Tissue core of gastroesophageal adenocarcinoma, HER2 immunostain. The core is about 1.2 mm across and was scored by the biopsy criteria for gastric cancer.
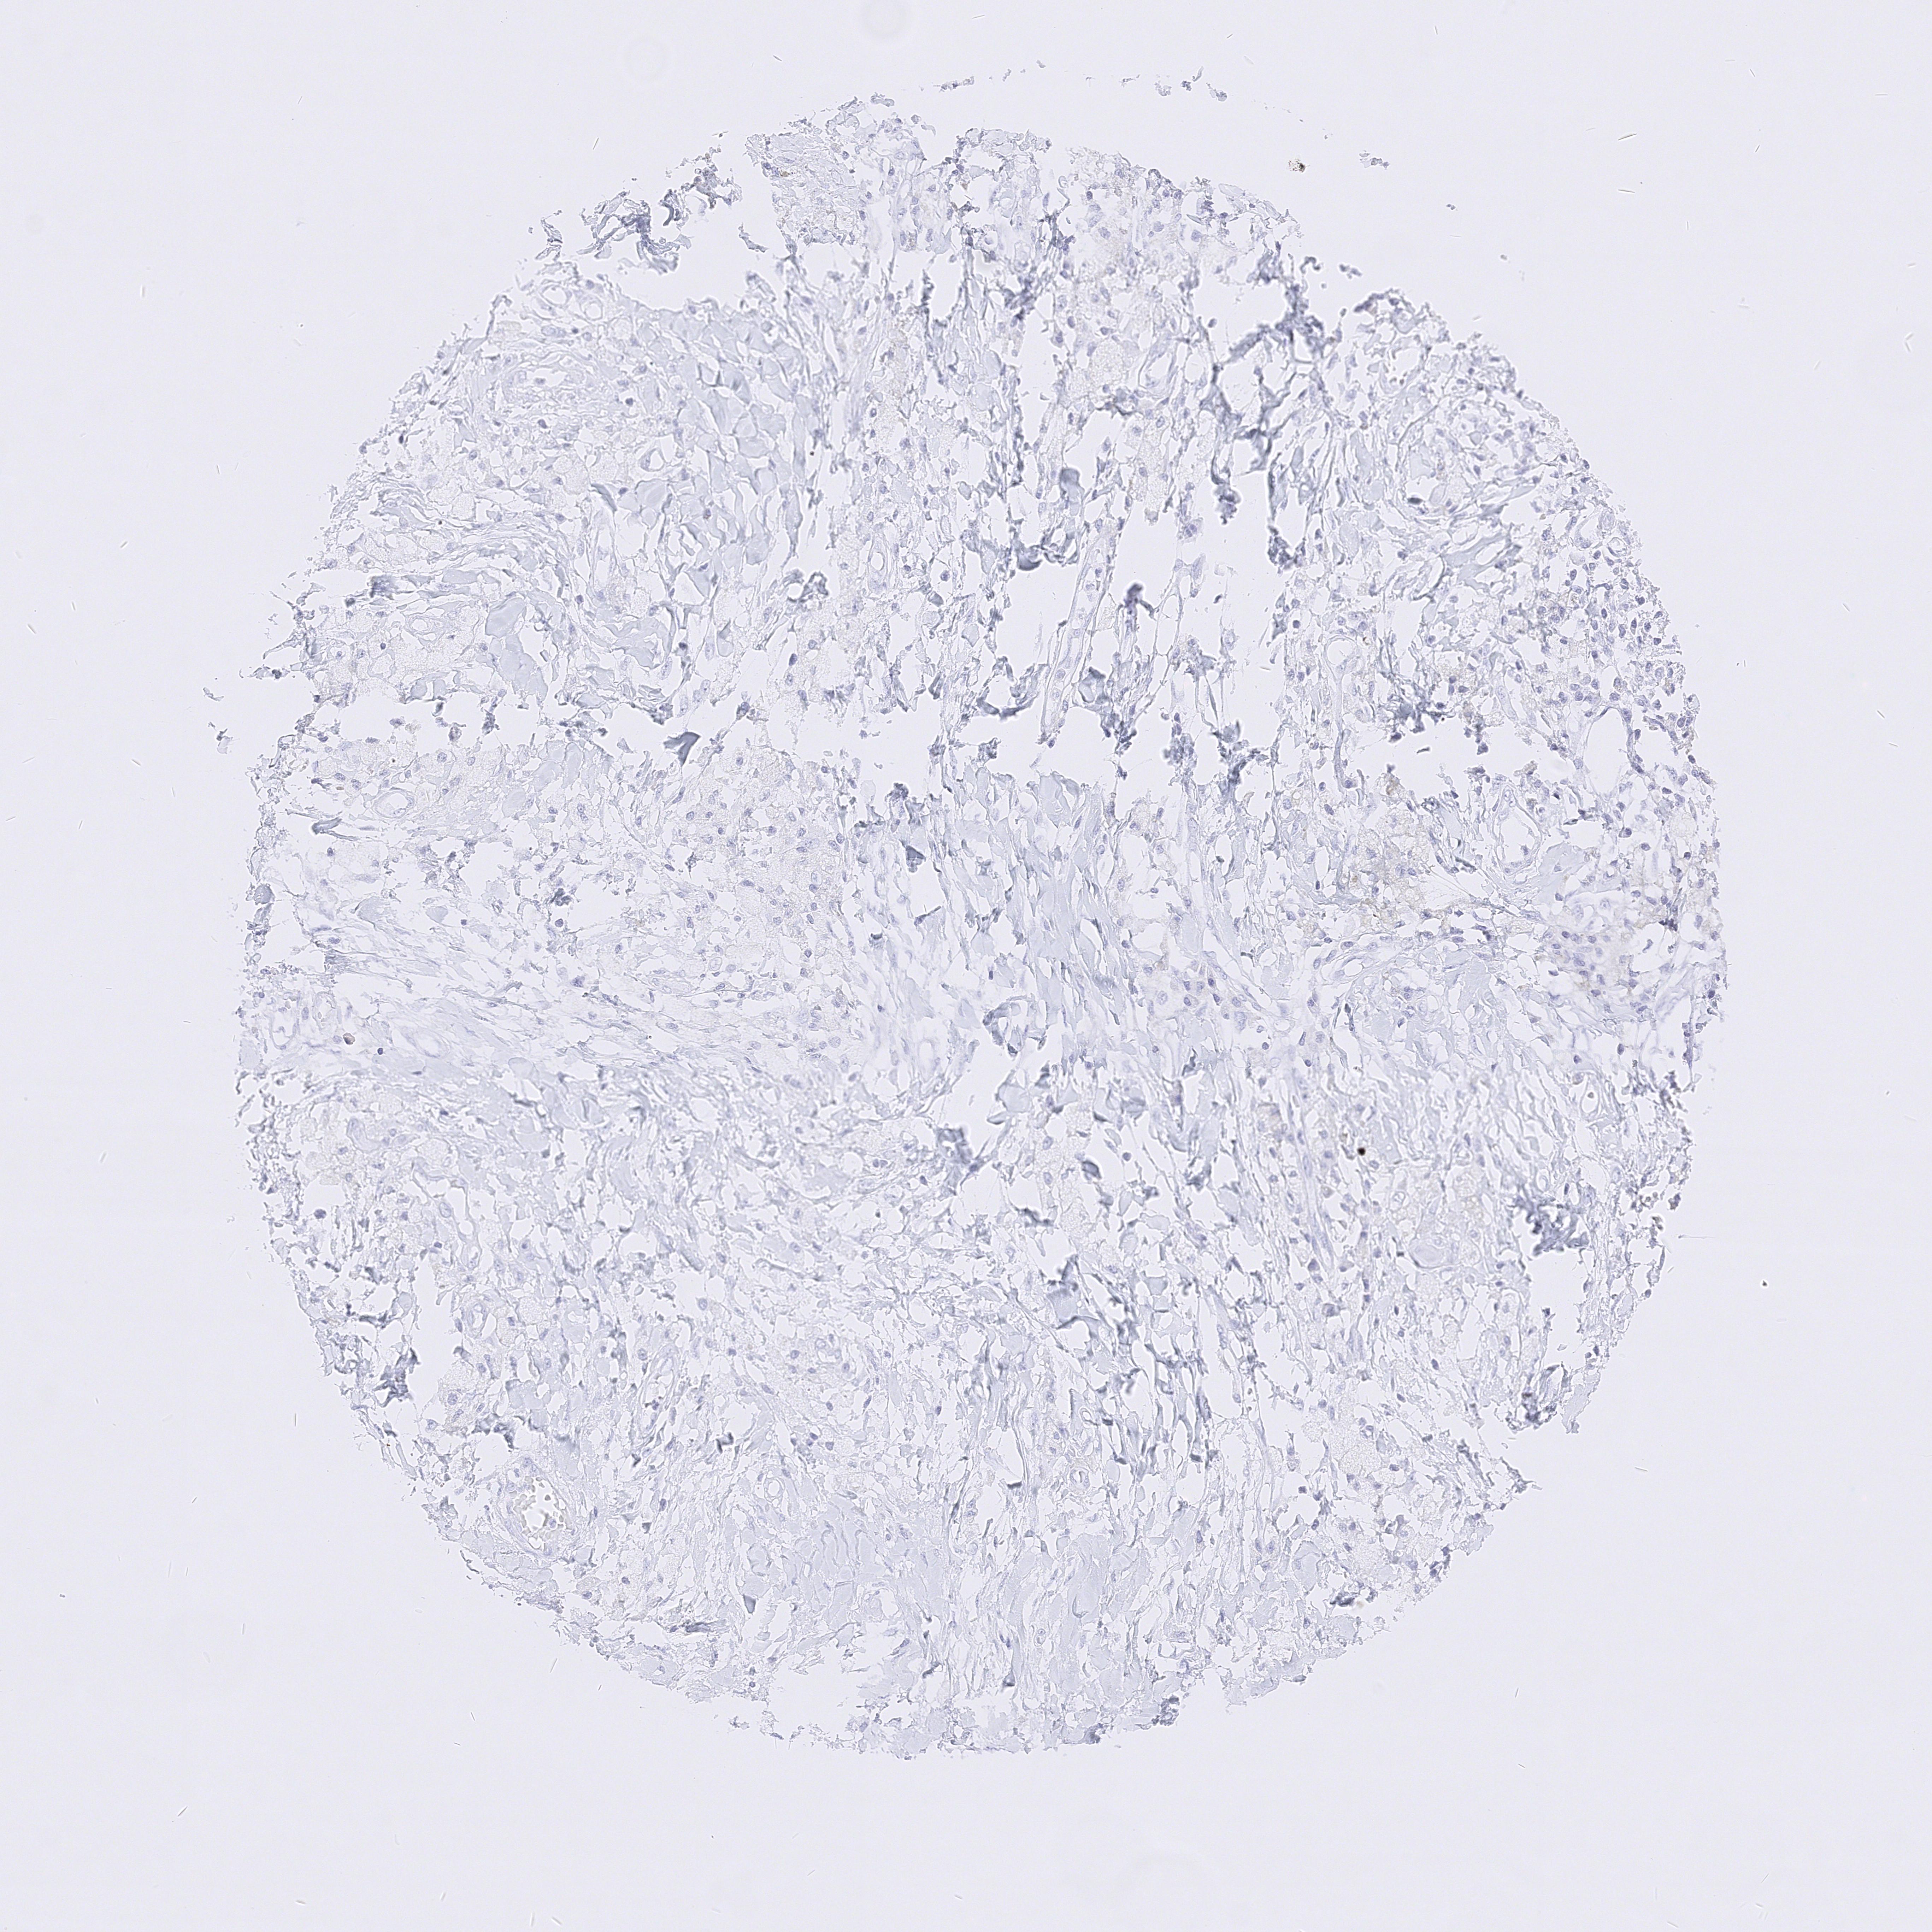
{"her2_ihc_score": "0", "interpretation": "negative"}